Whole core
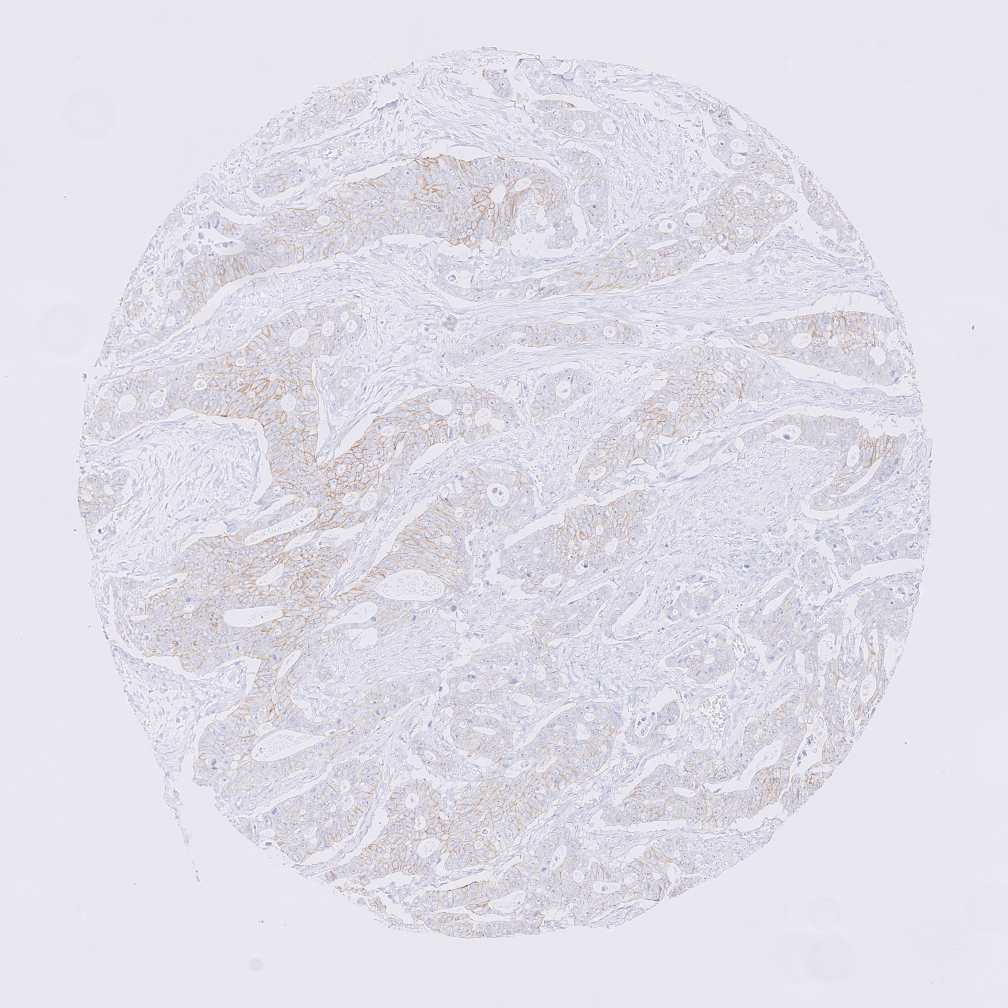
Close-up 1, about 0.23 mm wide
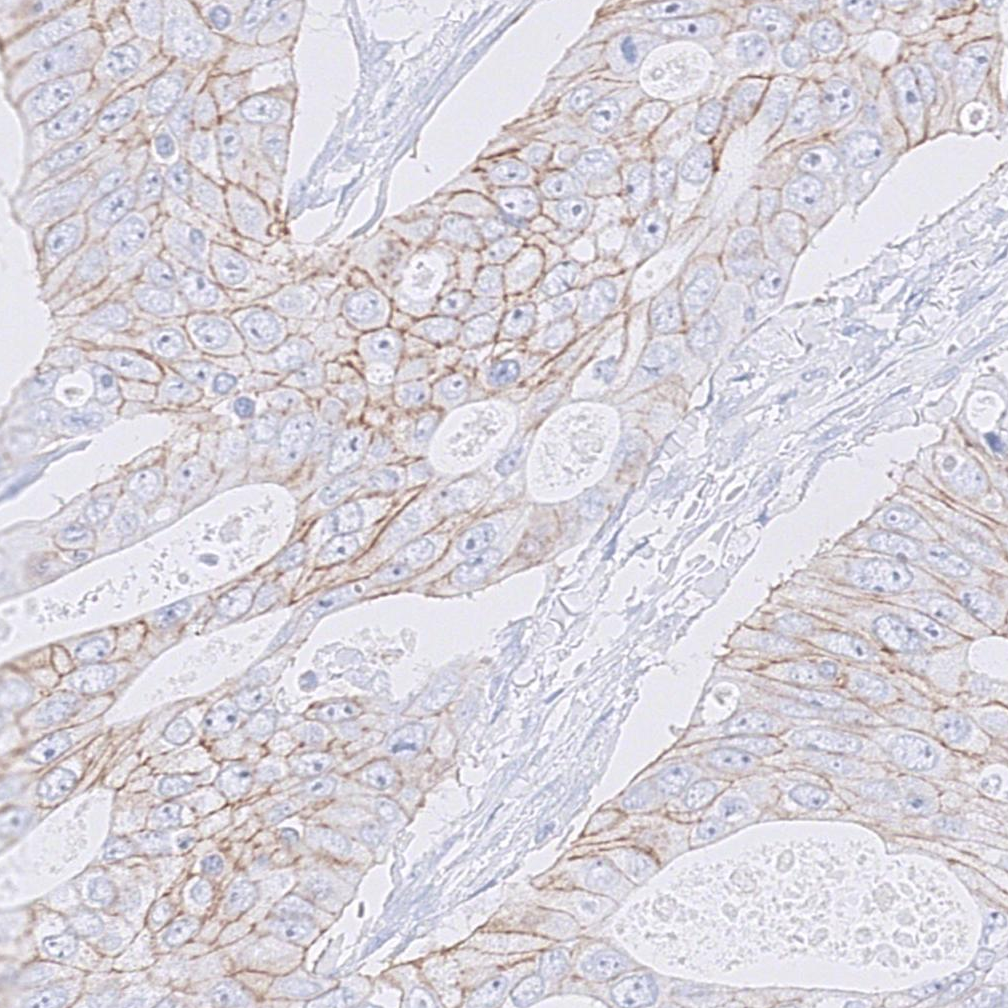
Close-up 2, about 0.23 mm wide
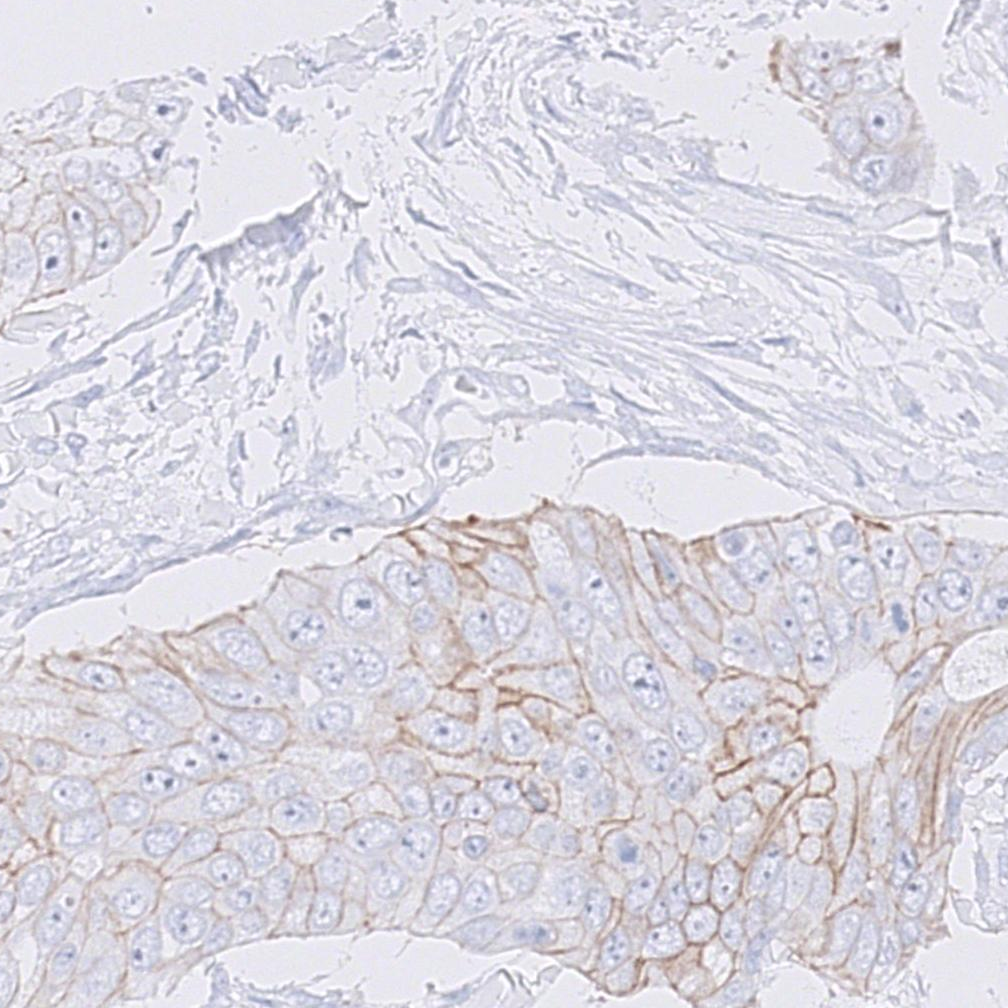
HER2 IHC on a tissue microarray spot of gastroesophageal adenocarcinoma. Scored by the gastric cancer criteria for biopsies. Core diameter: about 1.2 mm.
IHC score: 2+
Interpretation: equivocal. In situ hybridization is needed.
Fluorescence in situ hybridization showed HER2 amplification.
IHC 2+ with this result gives a final HER2 status of positive.